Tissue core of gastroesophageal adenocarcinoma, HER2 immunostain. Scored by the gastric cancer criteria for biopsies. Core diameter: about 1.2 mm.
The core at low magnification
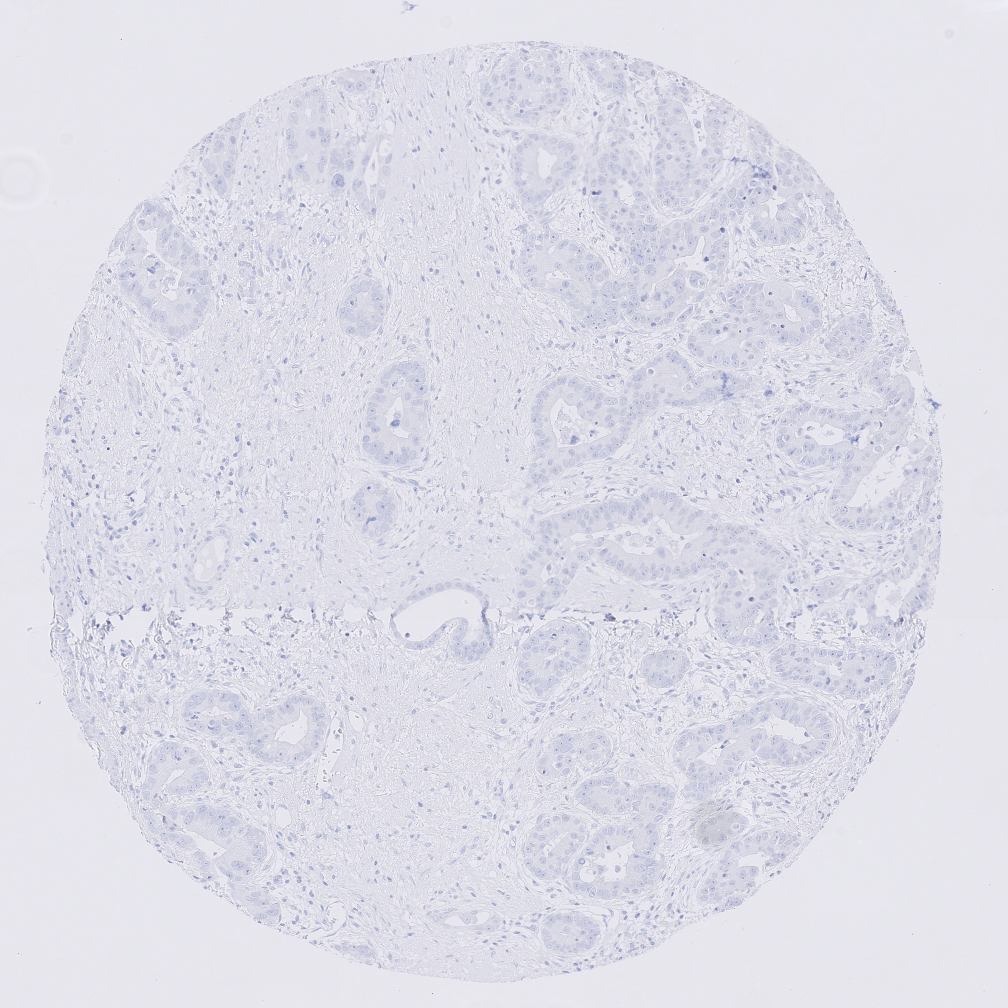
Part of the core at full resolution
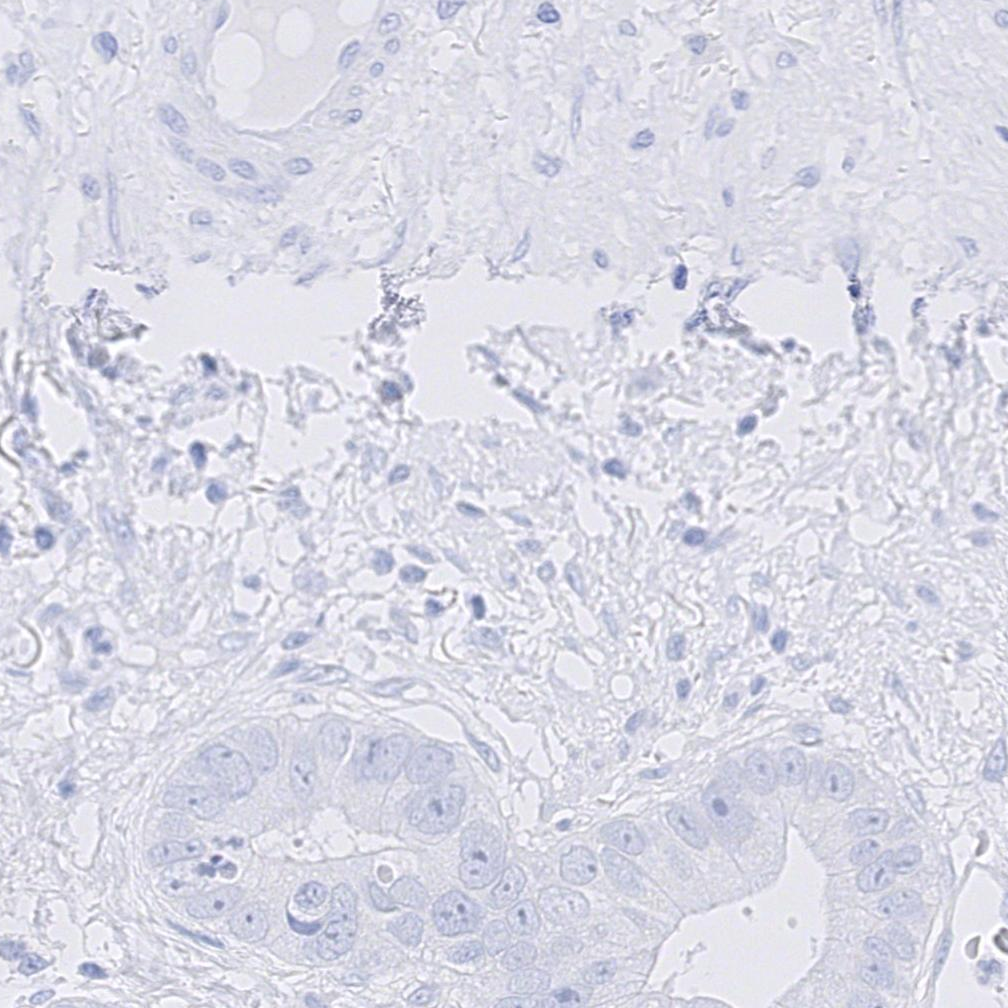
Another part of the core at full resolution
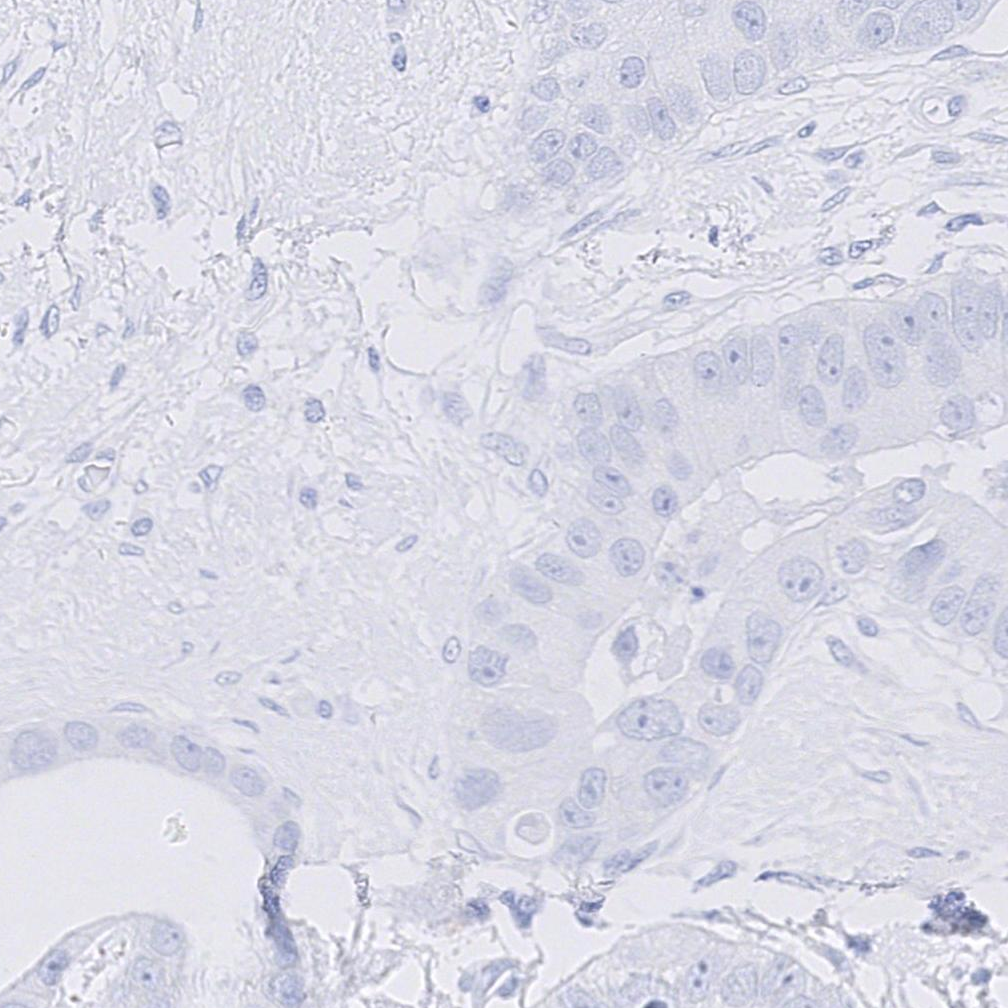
HER2 IHC score: 0
Interpretation: negative